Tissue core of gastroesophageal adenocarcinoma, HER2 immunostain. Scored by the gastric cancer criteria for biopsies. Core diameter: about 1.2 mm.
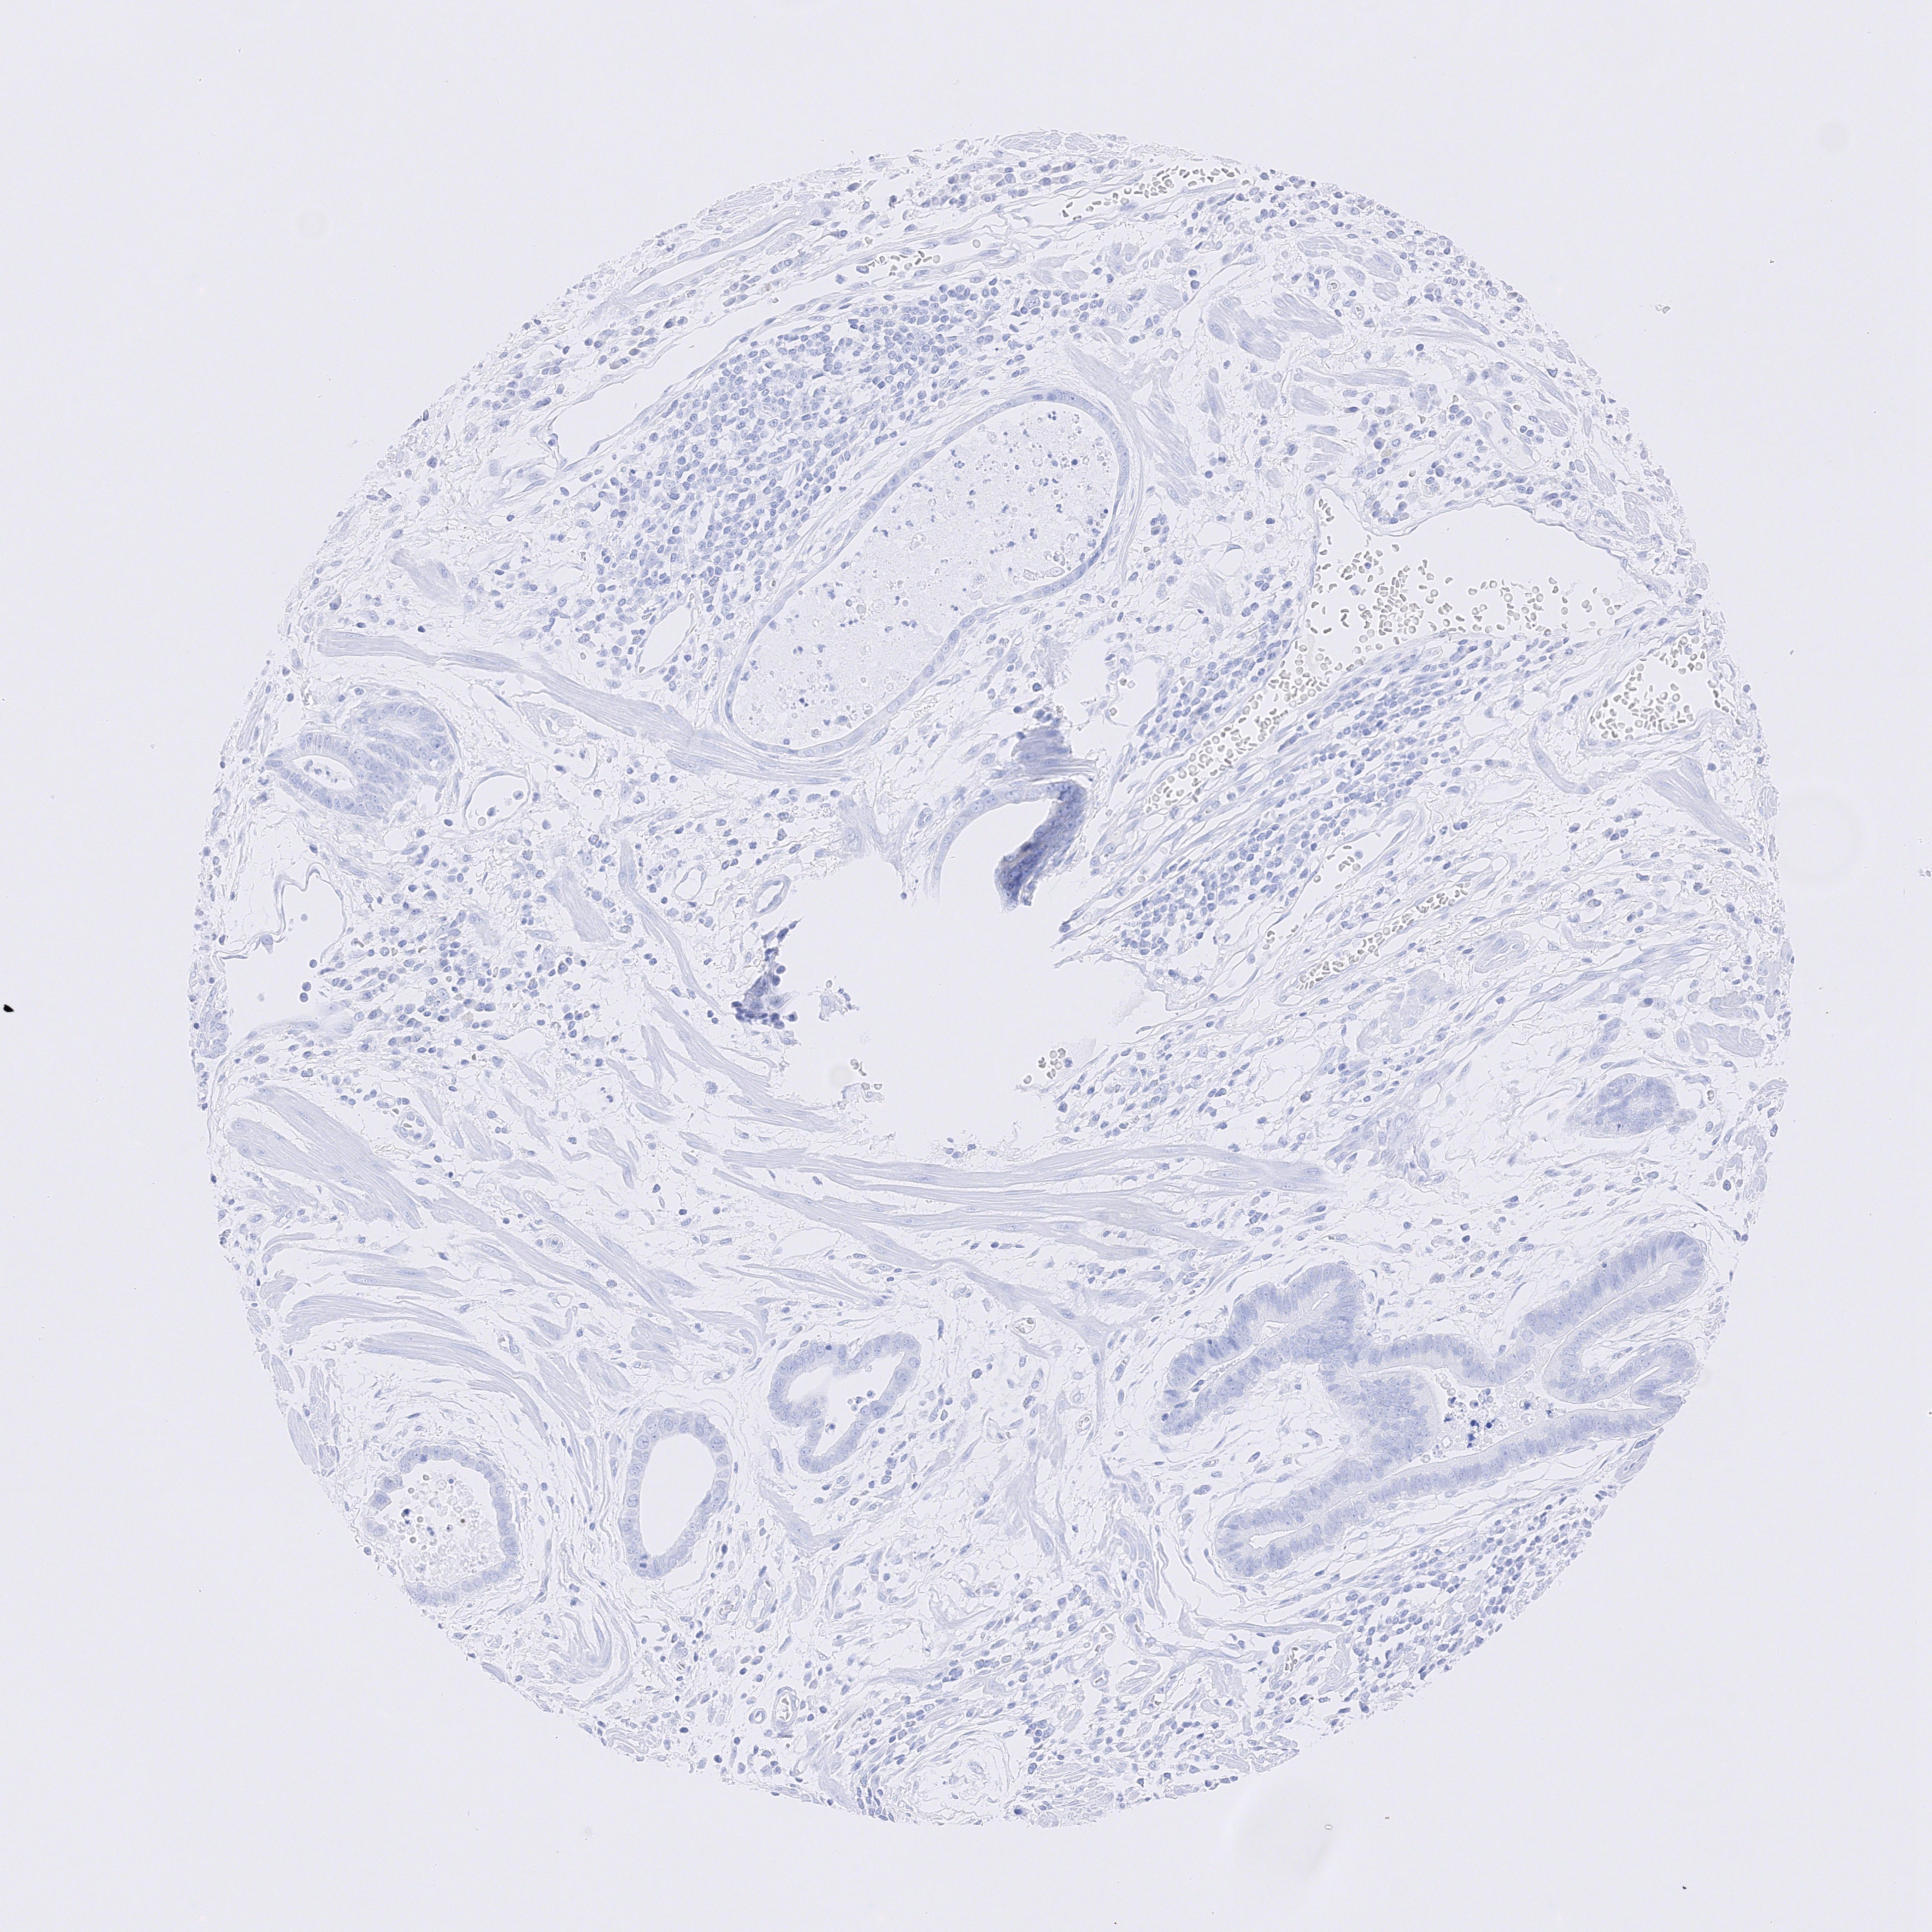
HER2 score: 0
Interpretation: negative